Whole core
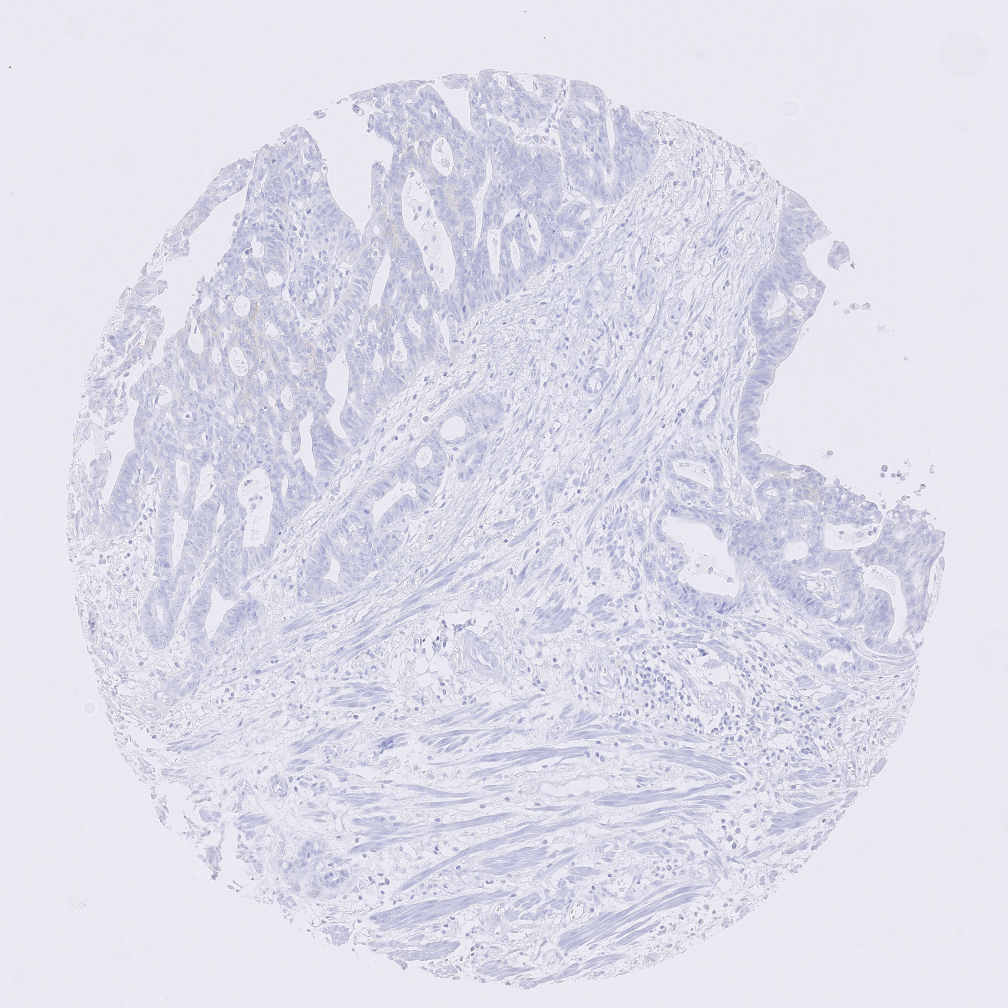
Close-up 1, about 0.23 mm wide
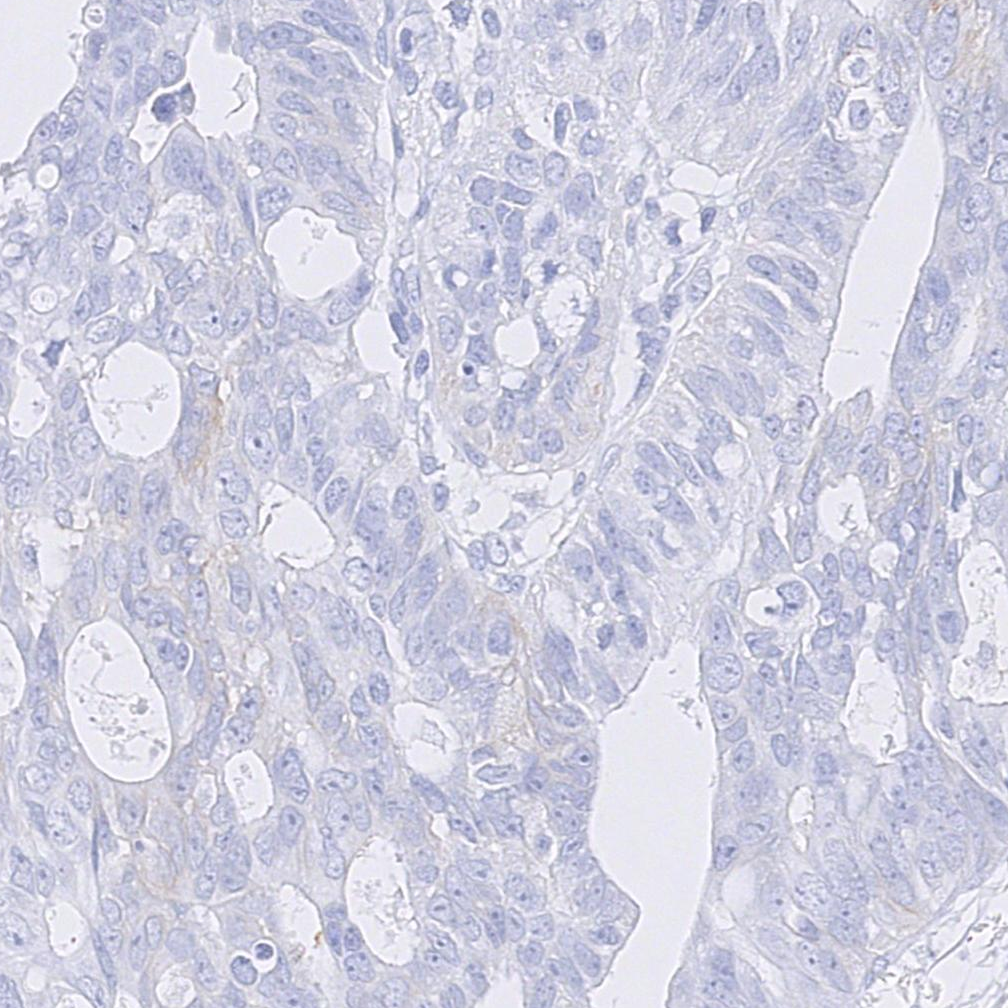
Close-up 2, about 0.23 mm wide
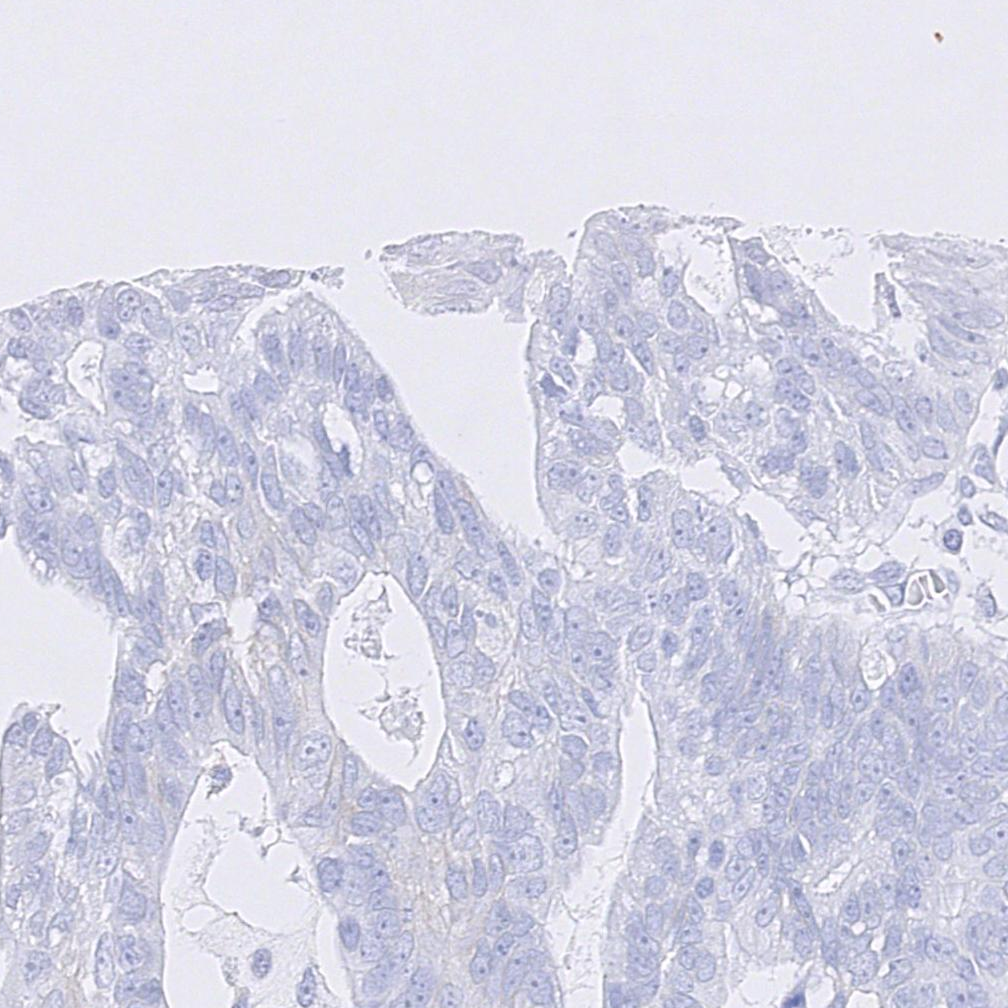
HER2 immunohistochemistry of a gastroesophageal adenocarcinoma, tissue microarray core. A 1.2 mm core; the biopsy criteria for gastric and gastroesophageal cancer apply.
HER2 score 0, negative.